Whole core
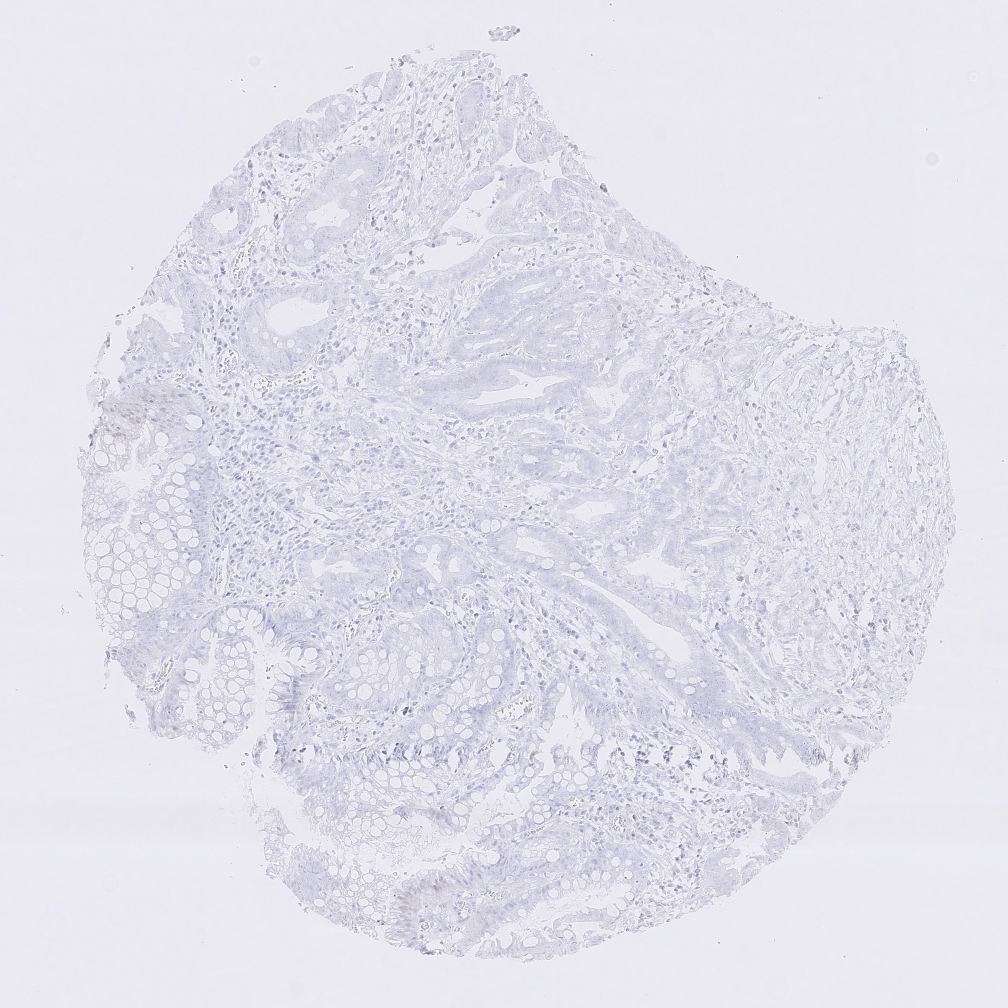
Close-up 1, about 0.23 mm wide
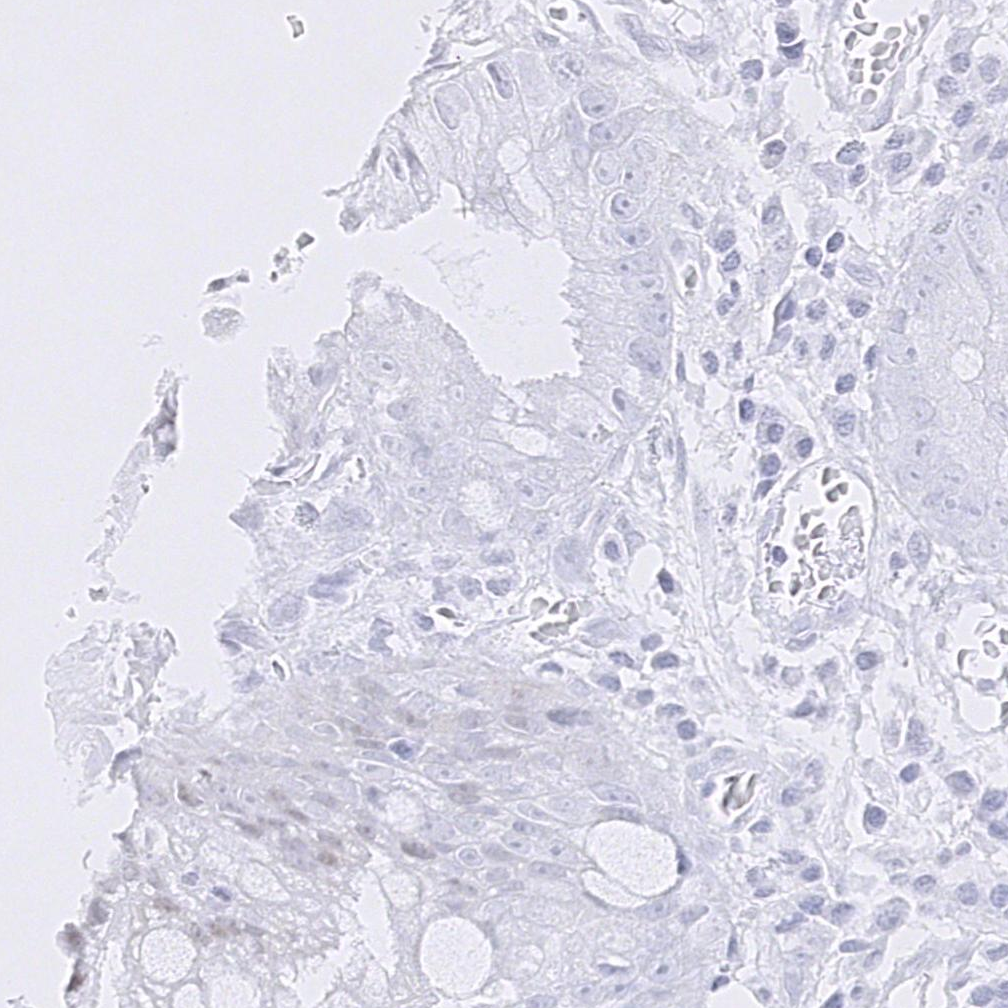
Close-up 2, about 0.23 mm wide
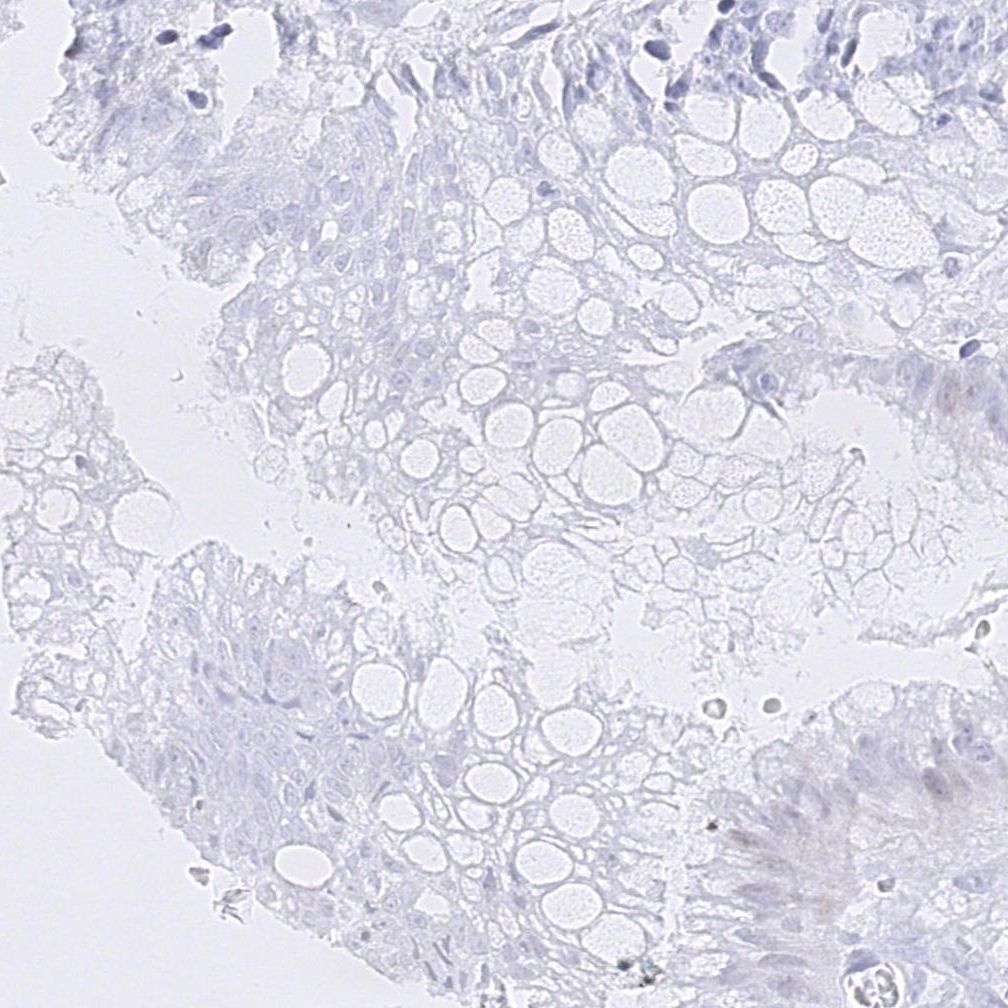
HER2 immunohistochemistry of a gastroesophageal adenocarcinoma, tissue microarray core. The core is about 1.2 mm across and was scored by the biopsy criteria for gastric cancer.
HER2 score 0, negative.